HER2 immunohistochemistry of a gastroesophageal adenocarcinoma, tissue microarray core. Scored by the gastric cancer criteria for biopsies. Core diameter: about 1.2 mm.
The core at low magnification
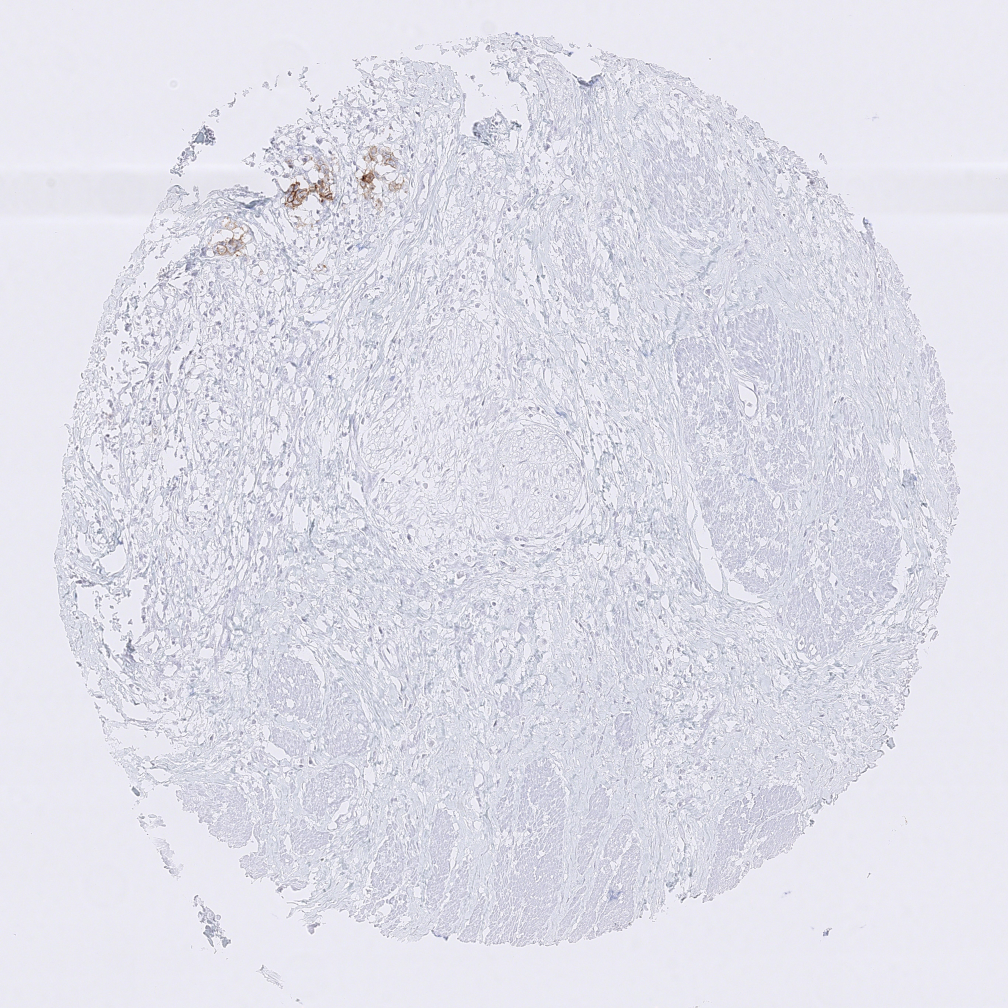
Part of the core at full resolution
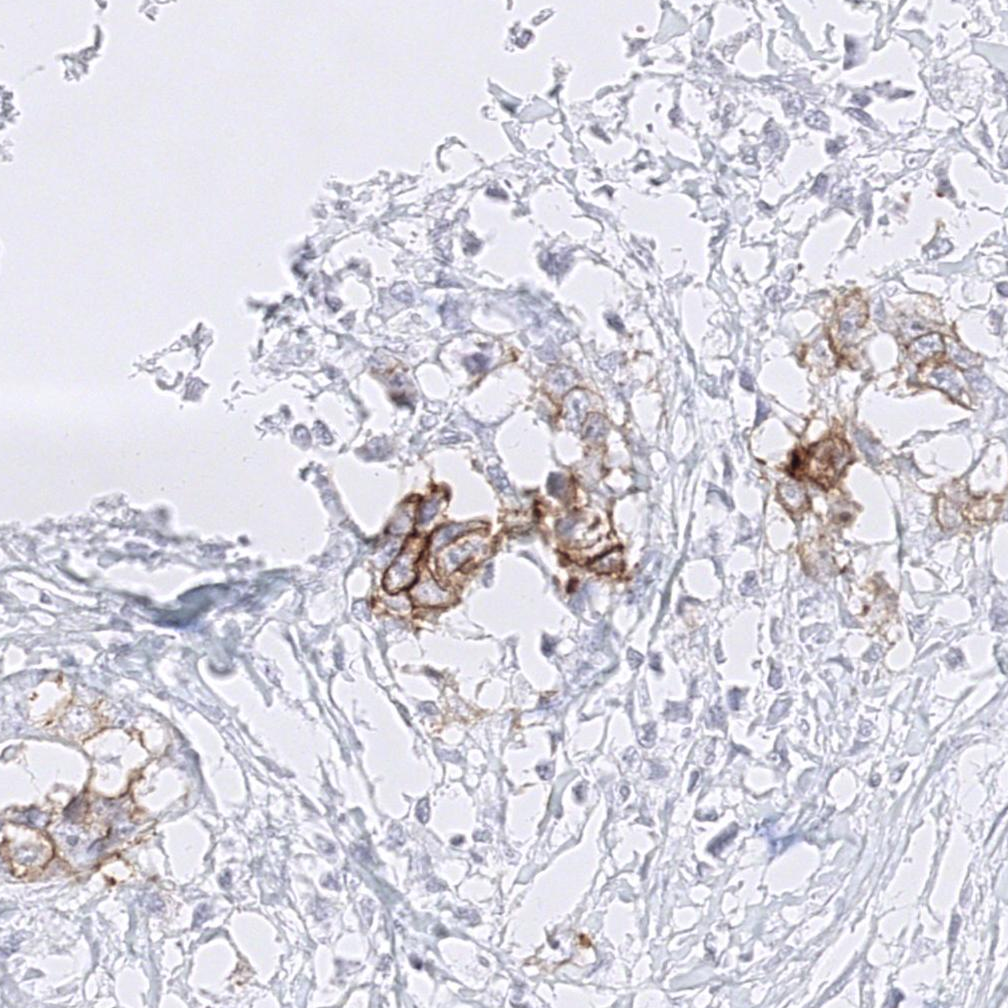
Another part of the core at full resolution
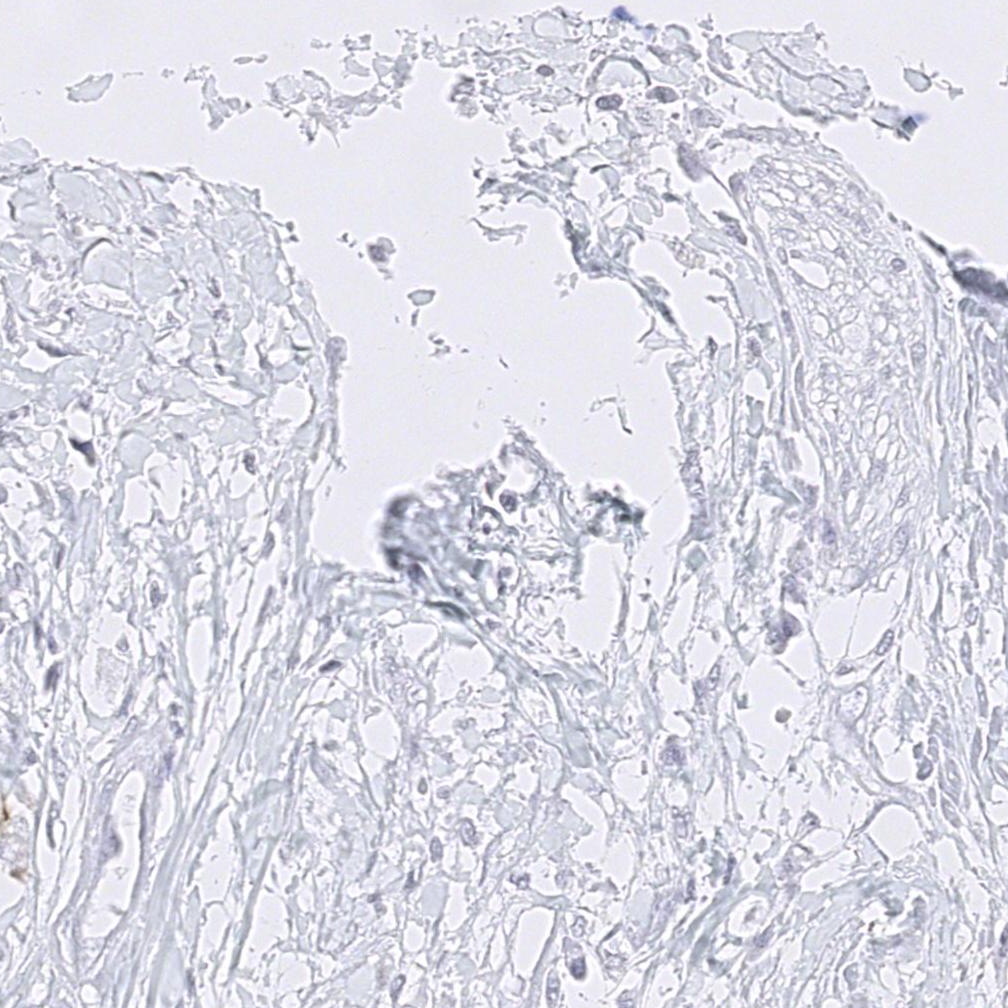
{"her2_score": "3+", "interpretation": "positive"}